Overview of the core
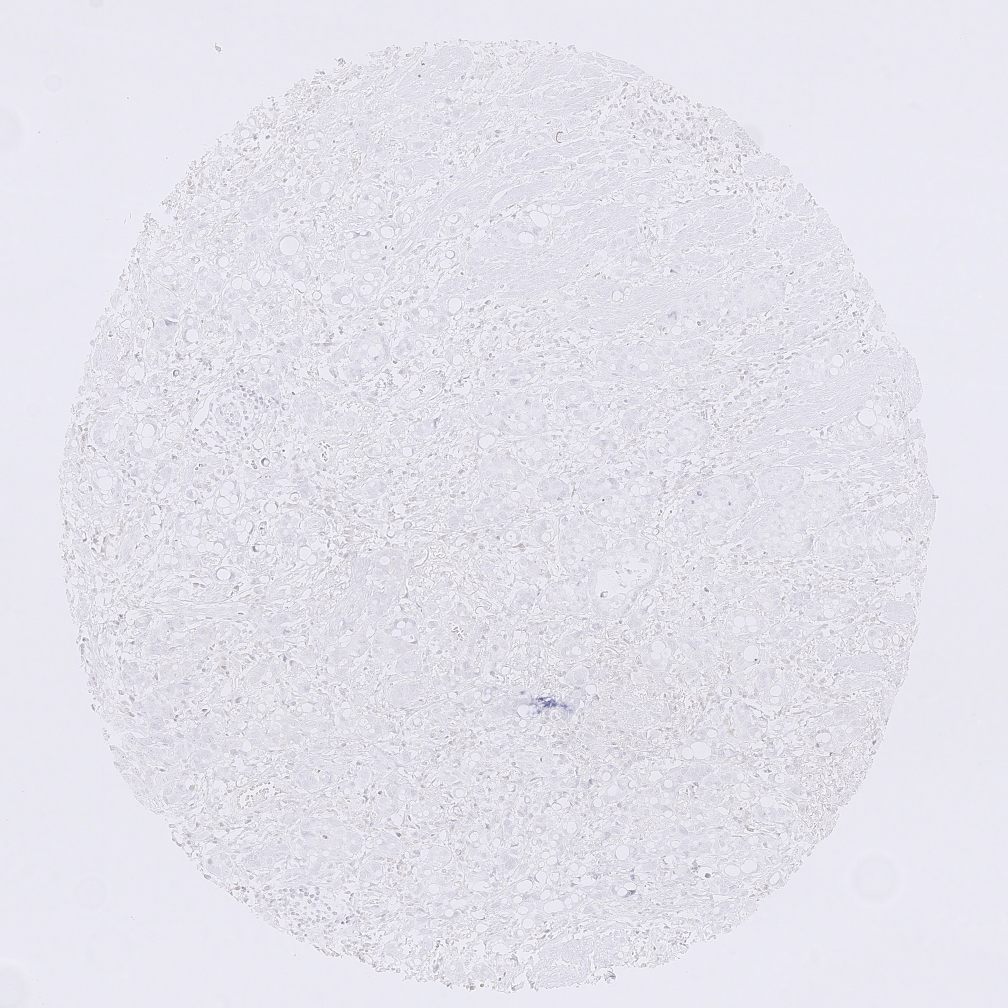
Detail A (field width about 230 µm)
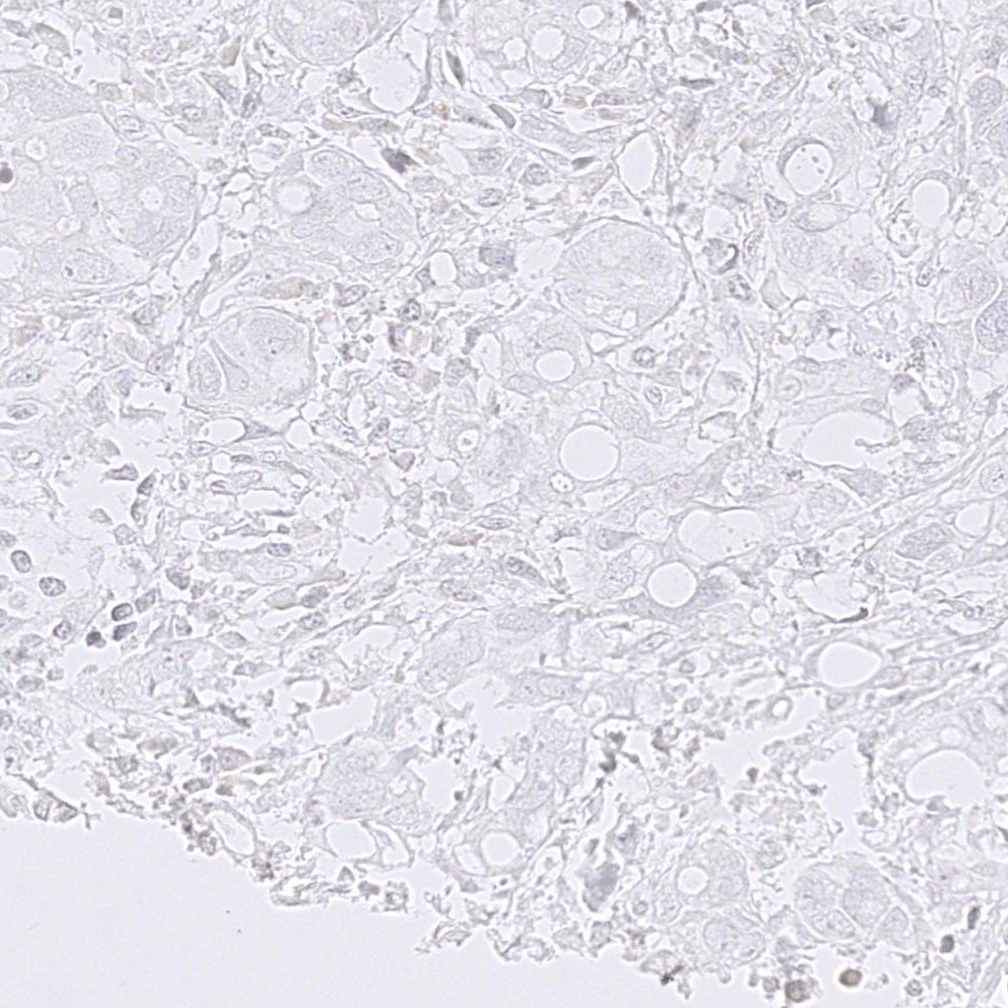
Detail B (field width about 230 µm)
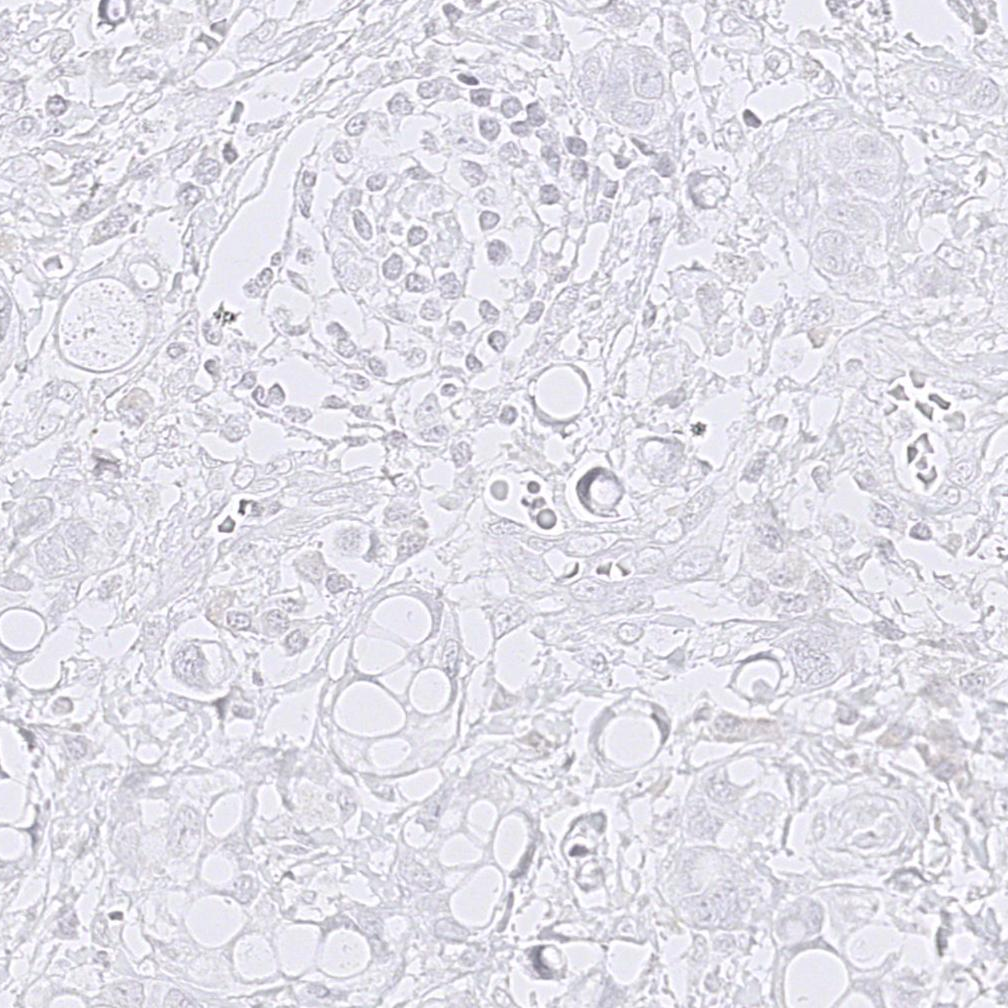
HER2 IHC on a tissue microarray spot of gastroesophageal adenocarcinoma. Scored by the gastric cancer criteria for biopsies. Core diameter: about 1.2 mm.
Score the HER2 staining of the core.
HER2 score: 0 (negative).